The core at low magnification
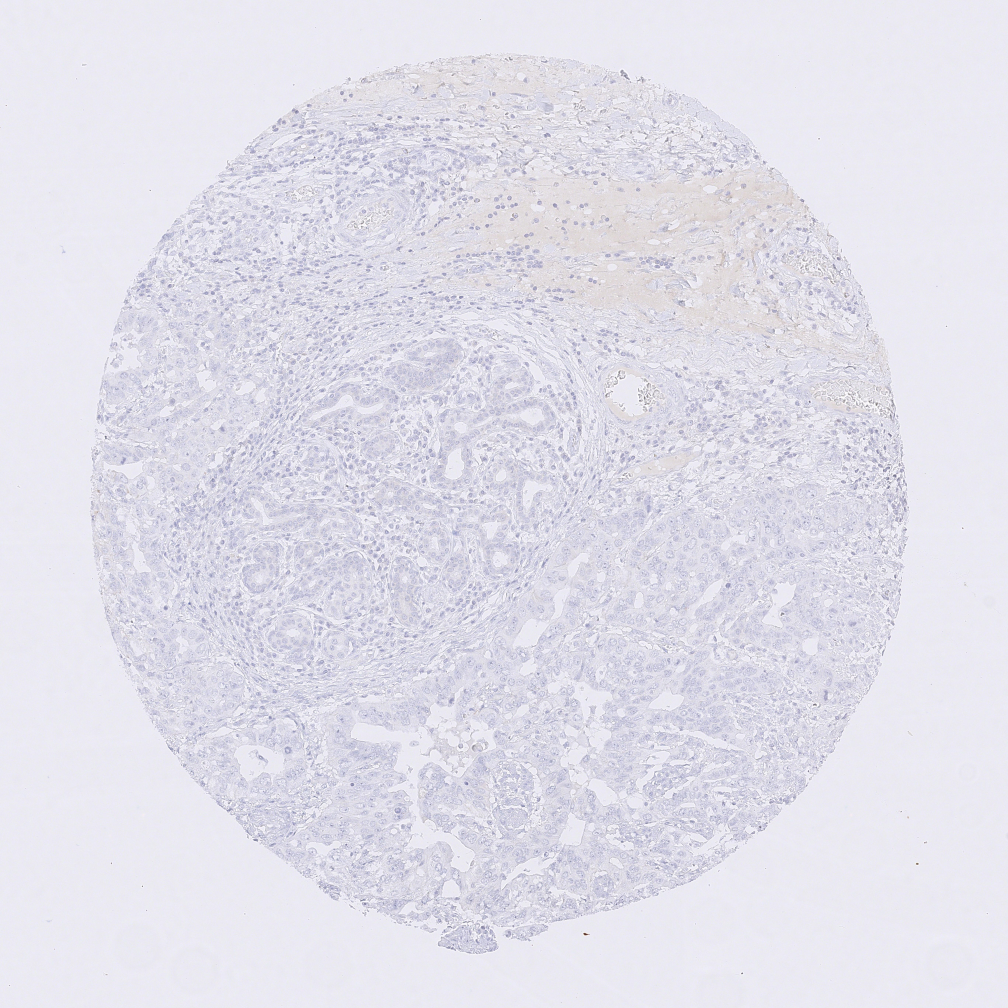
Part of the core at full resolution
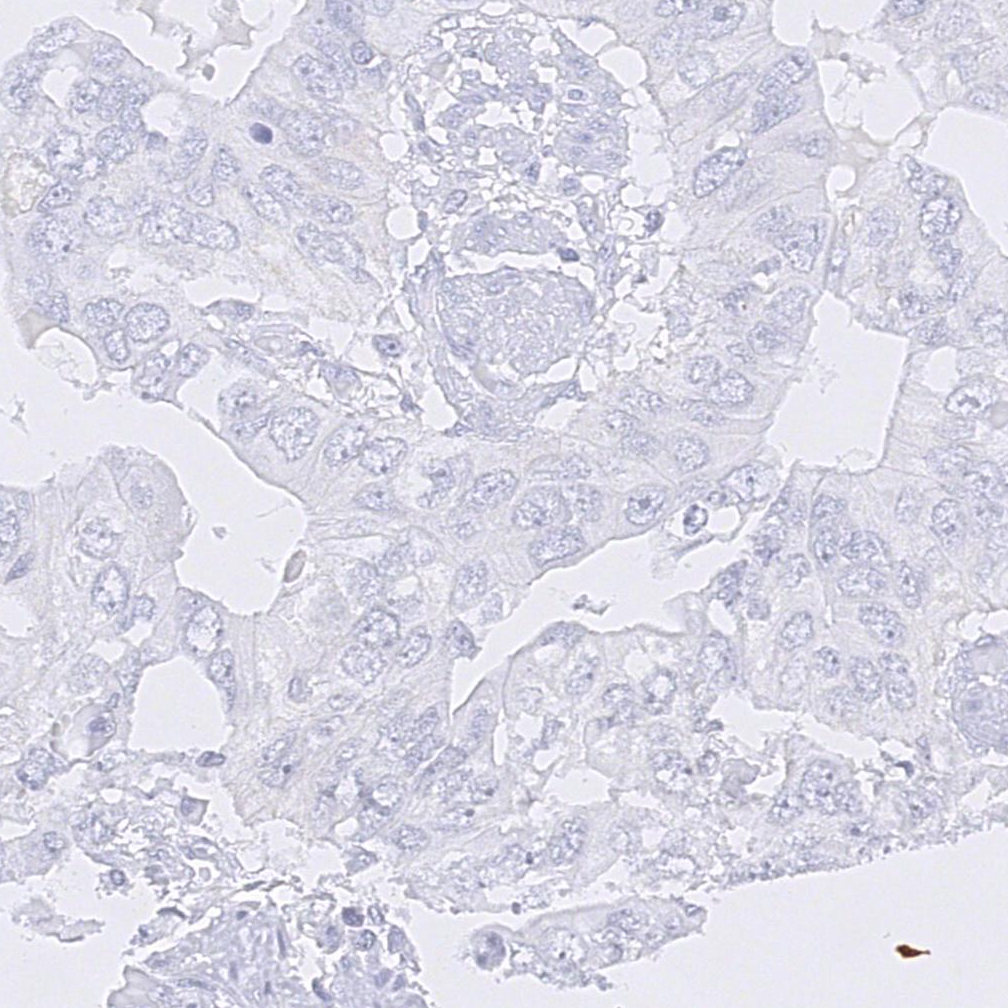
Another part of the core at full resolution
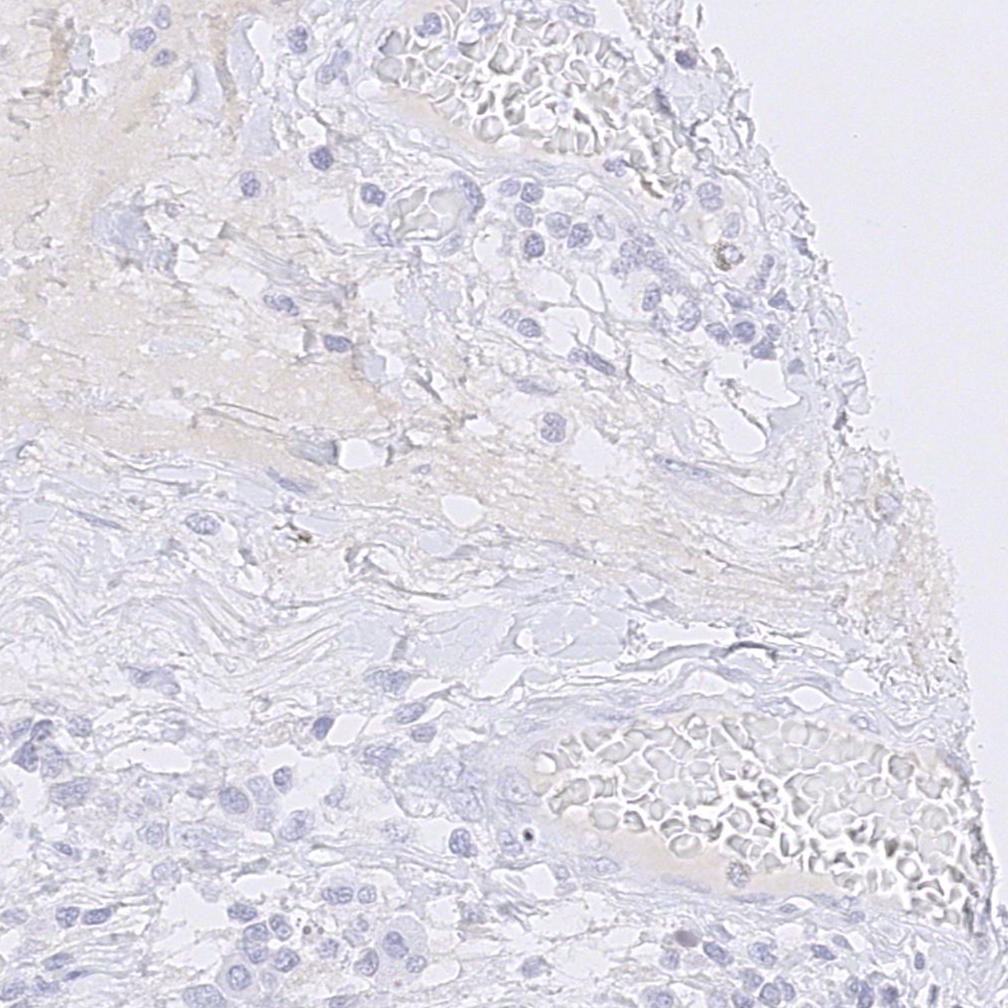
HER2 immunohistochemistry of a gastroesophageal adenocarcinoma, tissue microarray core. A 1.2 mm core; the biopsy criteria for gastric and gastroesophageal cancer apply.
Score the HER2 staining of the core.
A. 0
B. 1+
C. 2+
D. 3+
A. 0